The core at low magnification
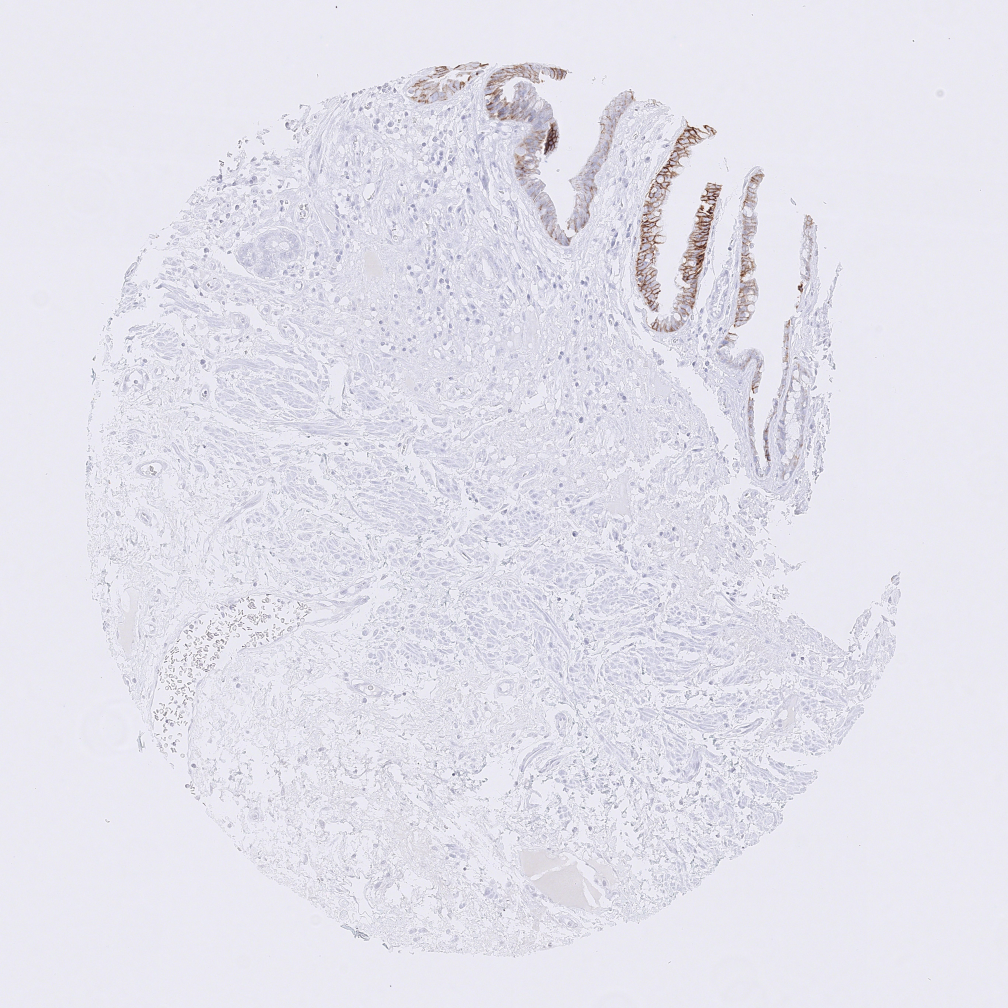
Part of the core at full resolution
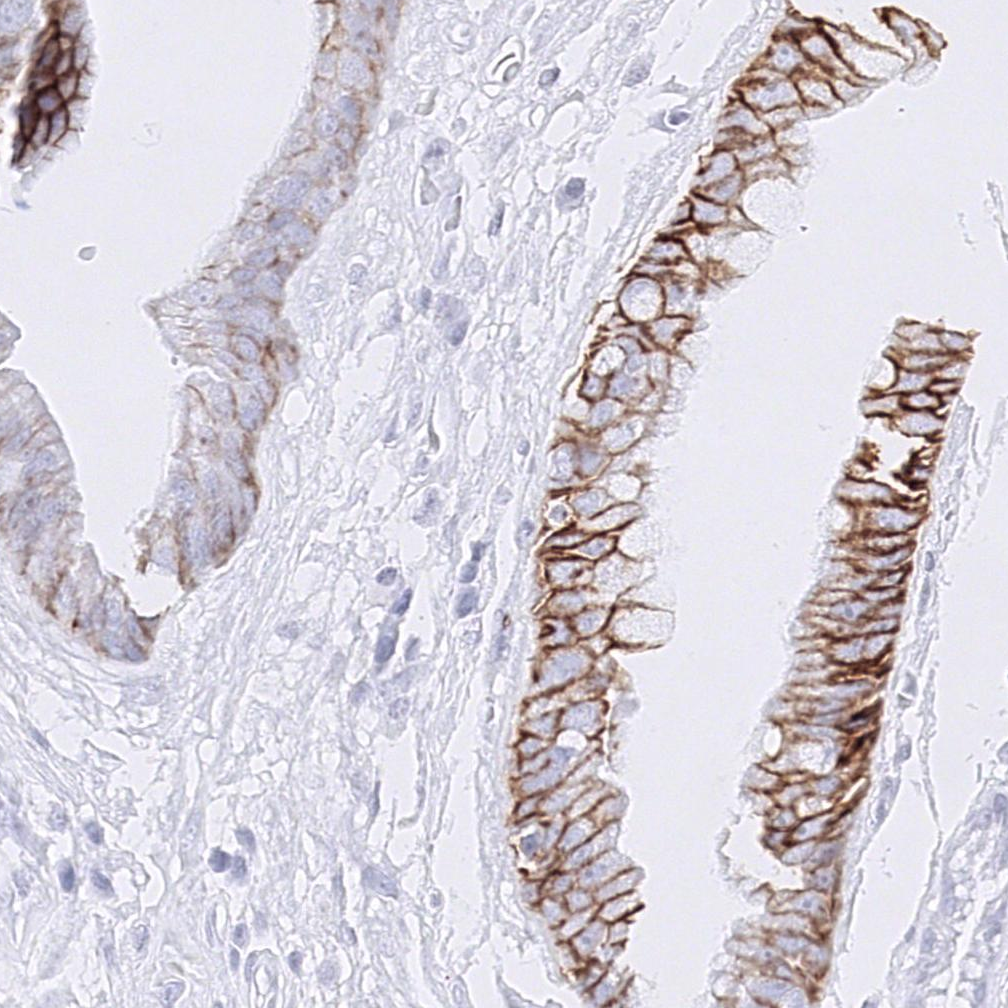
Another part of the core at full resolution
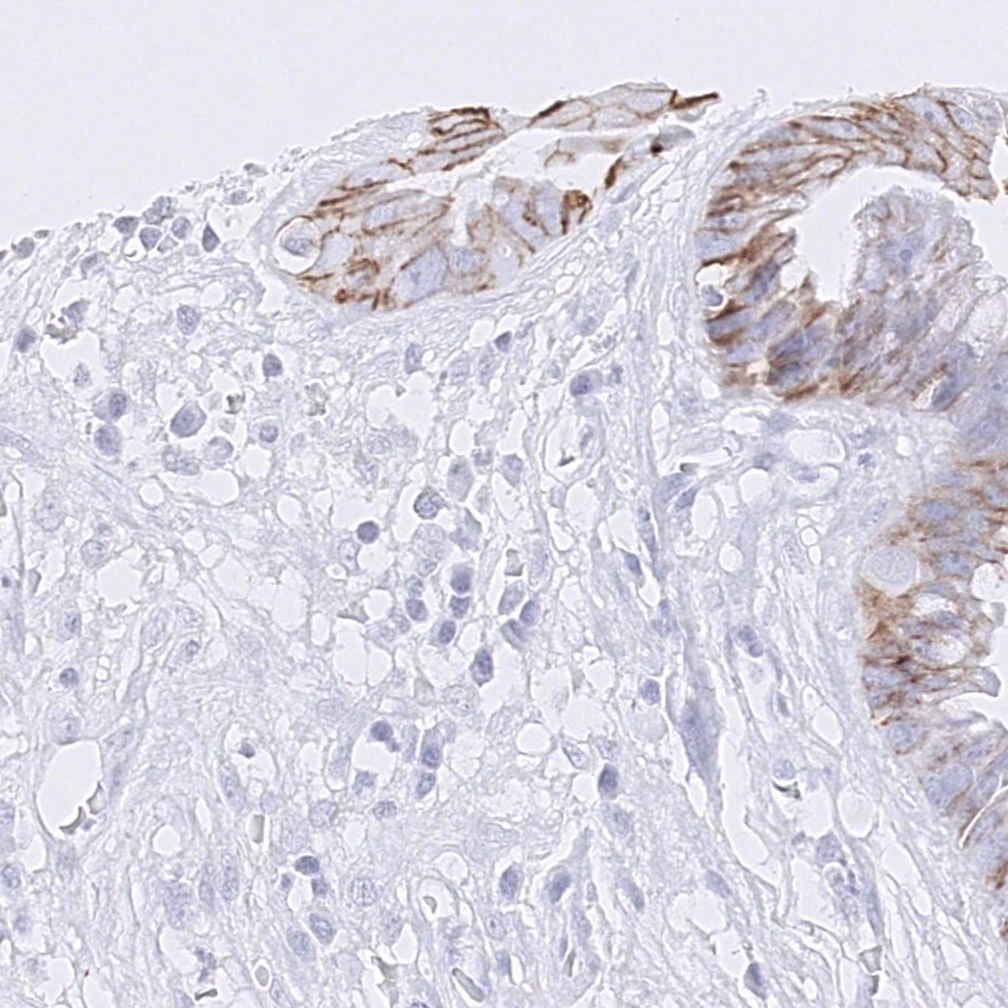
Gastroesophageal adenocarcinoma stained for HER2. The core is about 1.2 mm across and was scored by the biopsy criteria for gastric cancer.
{"her2_ihc_score": "2+", "interpretation": "equivocal"}
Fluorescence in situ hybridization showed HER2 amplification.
Final HER2 status: positive.